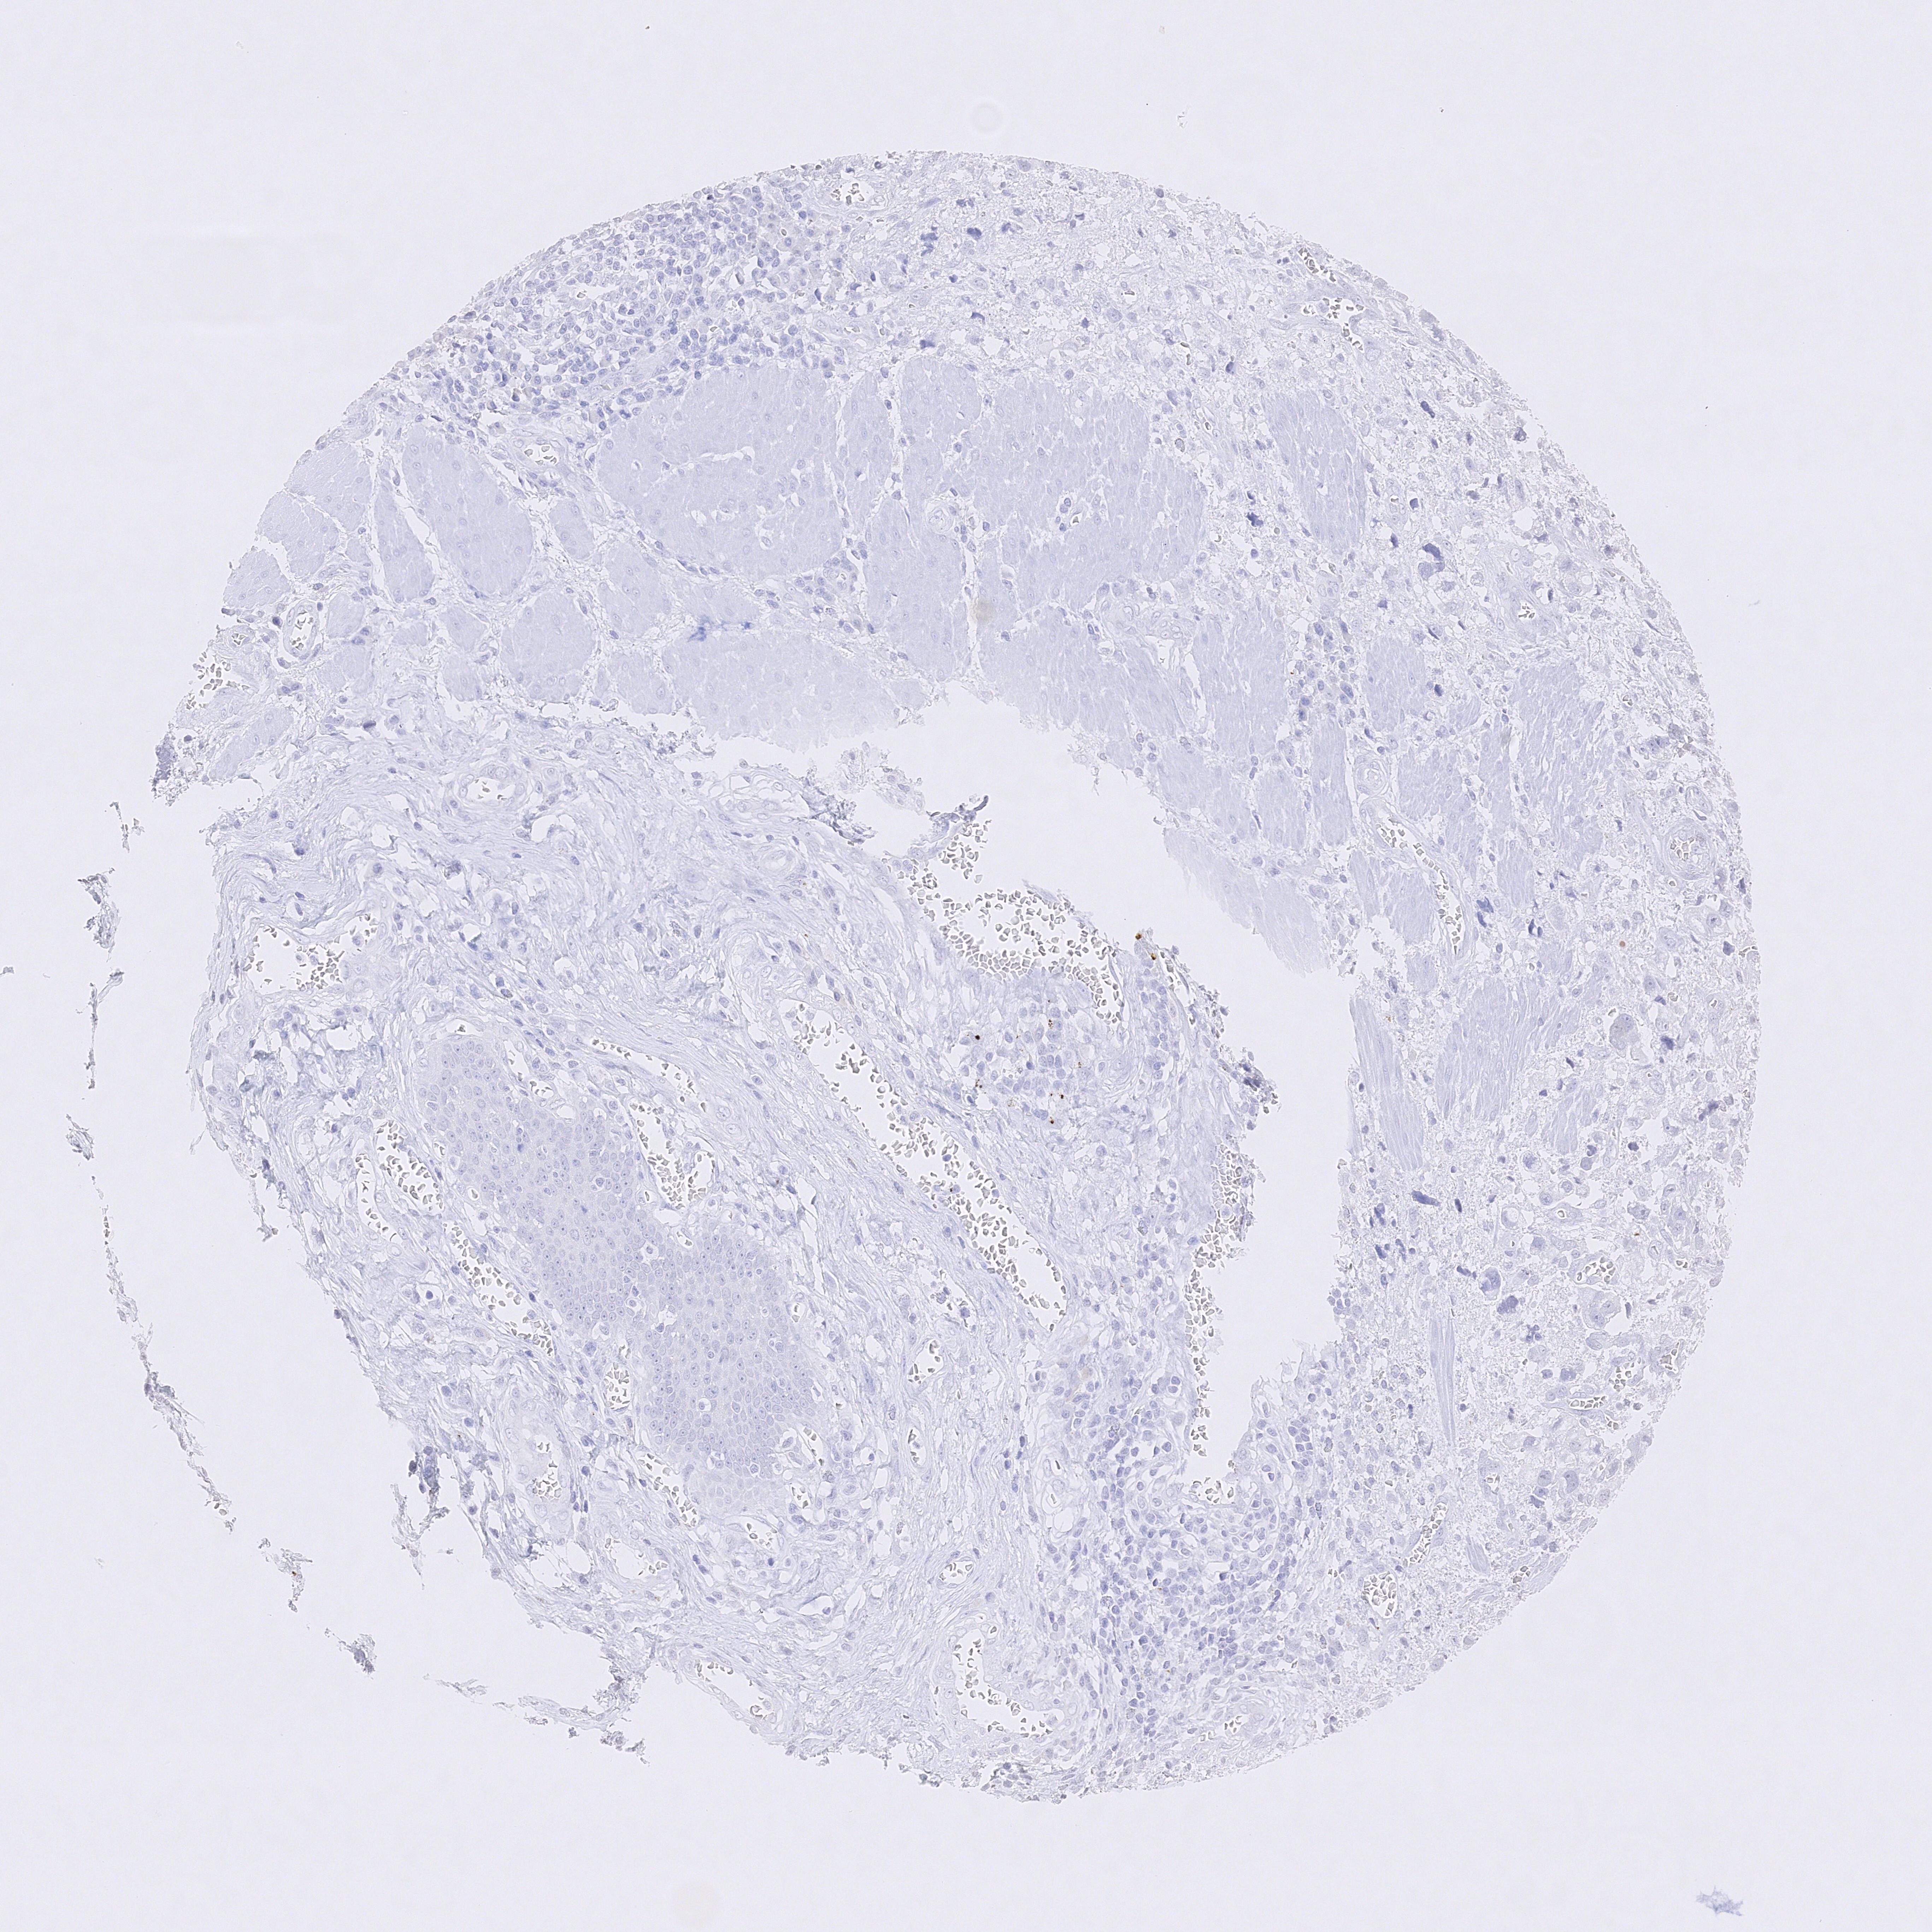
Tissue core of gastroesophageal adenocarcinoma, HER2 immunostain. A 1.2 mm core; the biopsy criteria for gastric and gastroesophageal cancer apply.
HER2 IHC score: 0, negative. This score means no group of 5 or more tumor cells with membrane staining.